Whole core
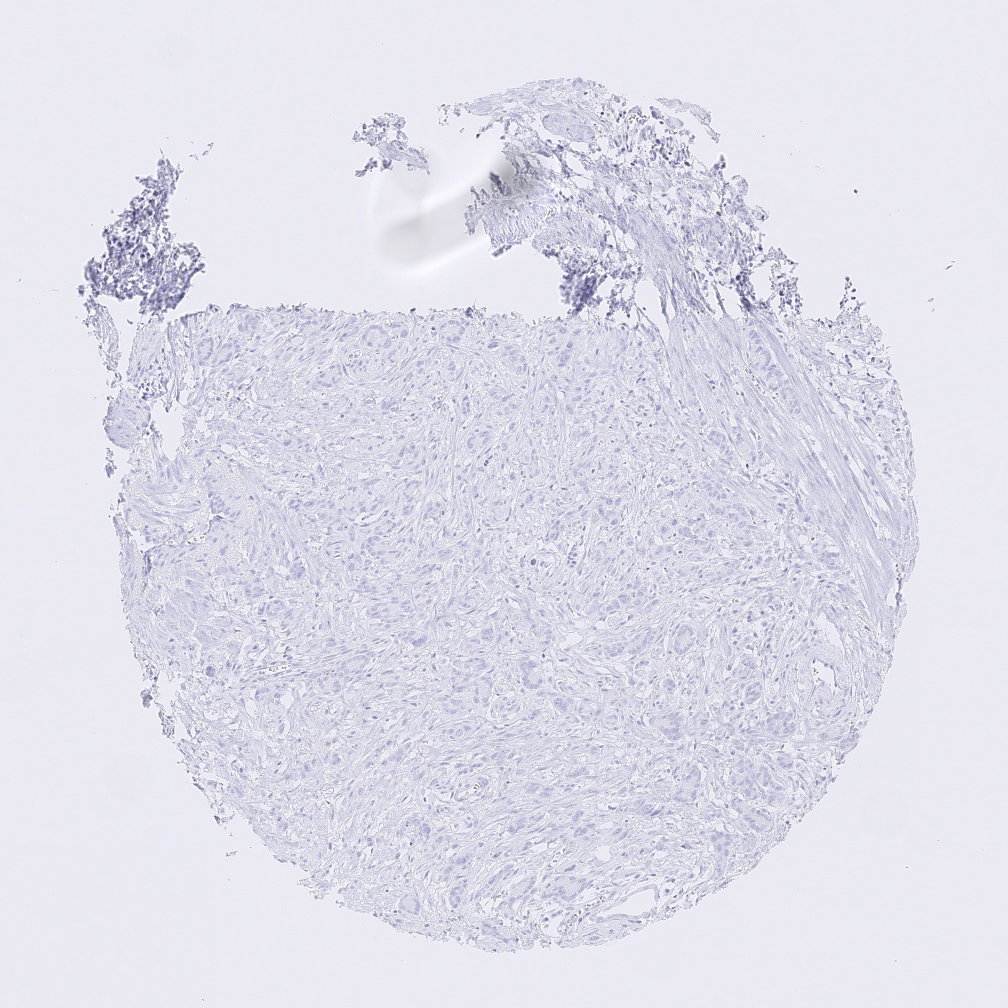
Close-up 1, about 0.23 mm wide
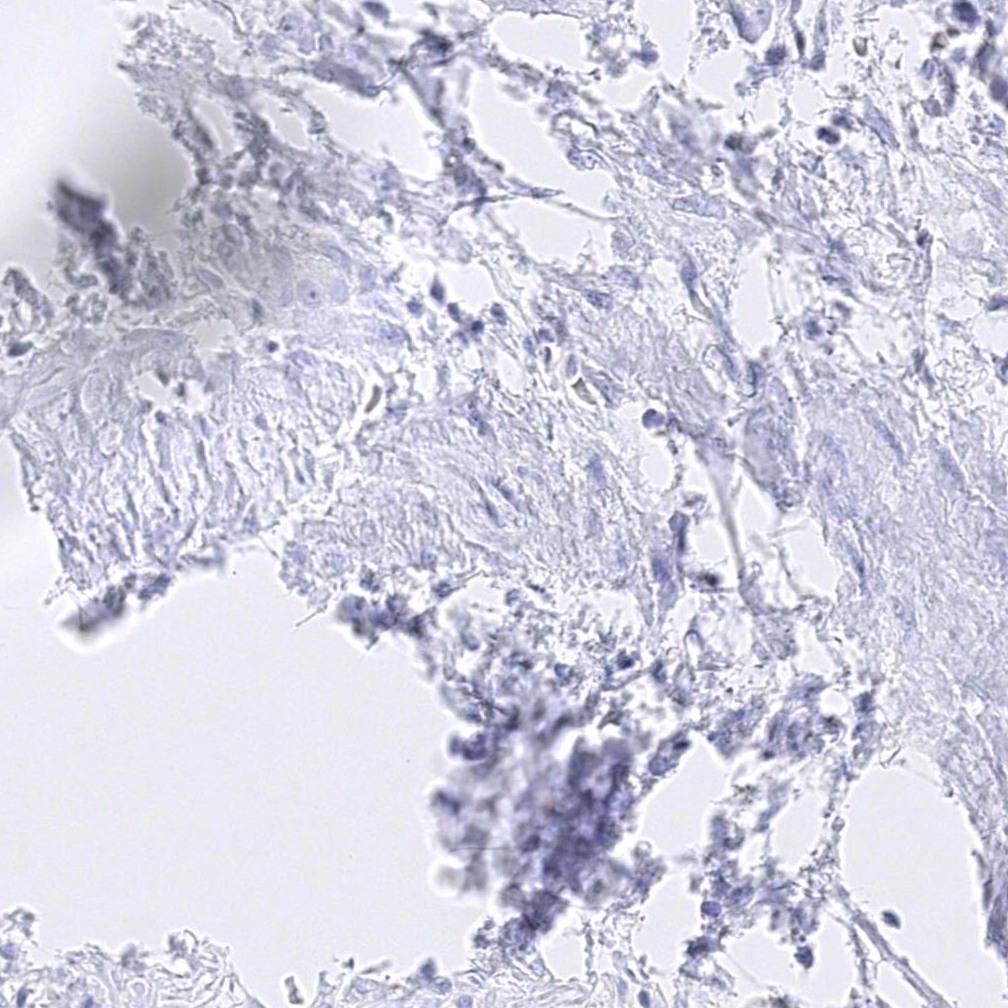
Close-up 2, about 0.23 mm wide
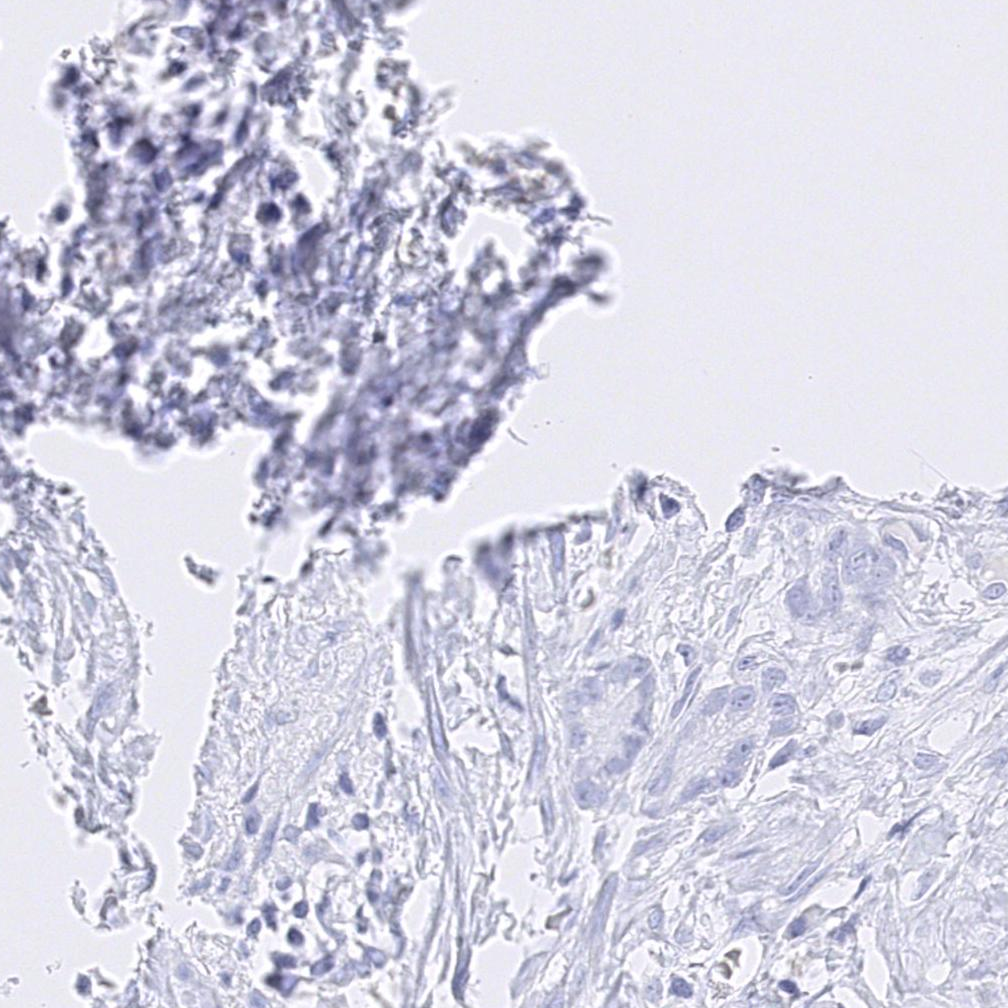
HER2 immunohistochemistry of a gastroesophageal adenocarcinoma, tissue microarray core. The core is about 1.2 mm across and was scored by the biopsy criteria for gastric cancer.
HER2 score: 0
Interpretation: negative